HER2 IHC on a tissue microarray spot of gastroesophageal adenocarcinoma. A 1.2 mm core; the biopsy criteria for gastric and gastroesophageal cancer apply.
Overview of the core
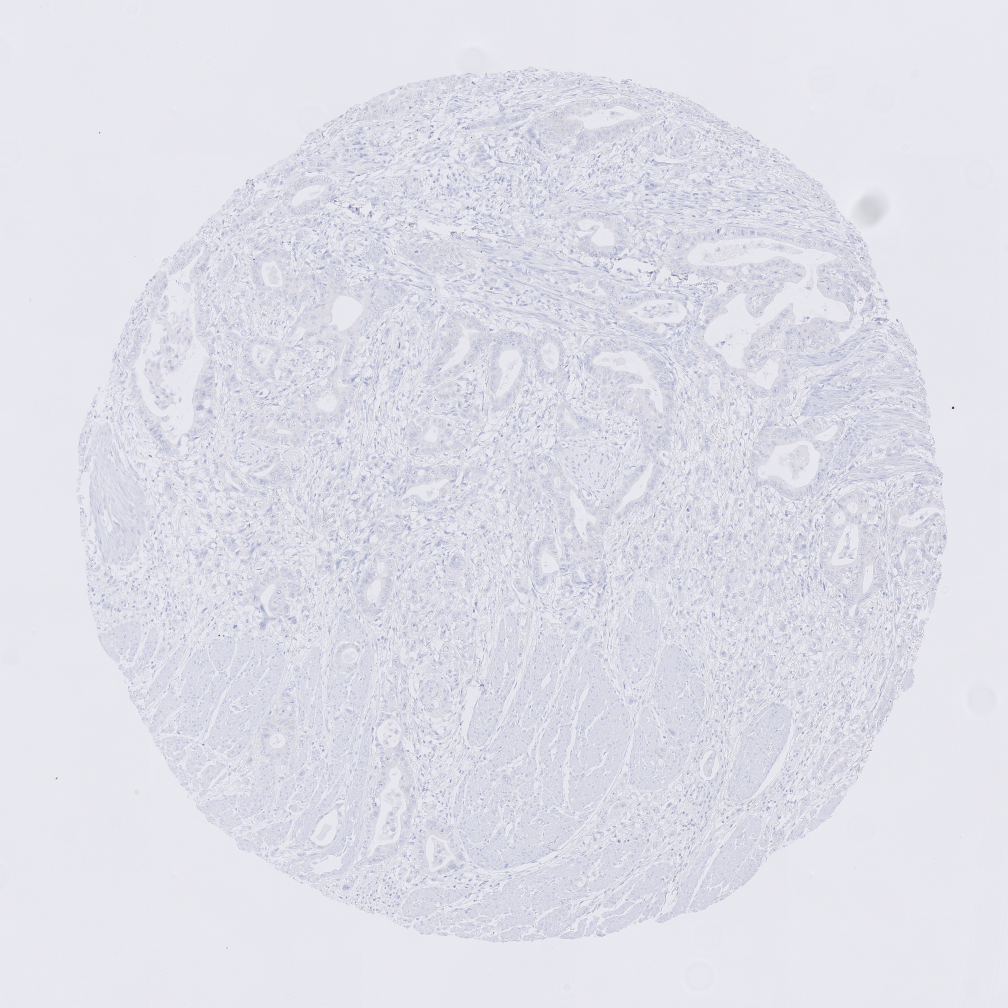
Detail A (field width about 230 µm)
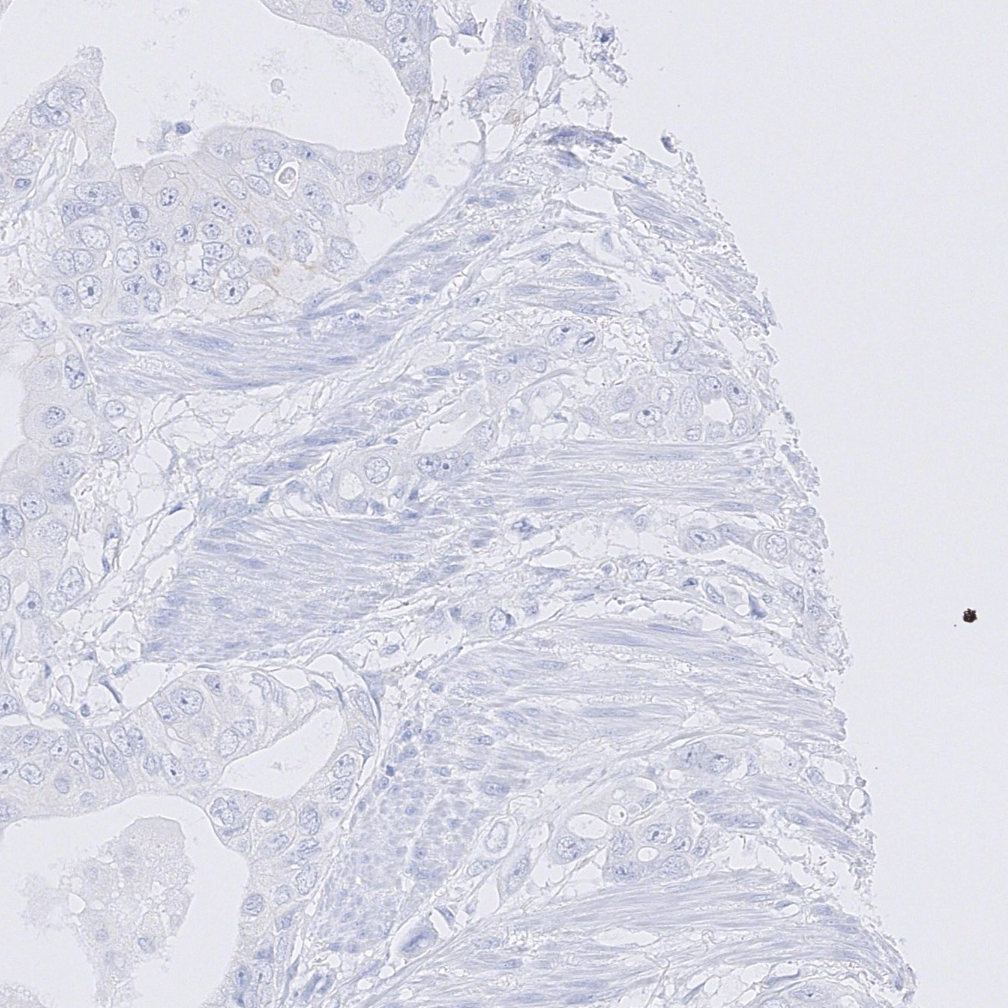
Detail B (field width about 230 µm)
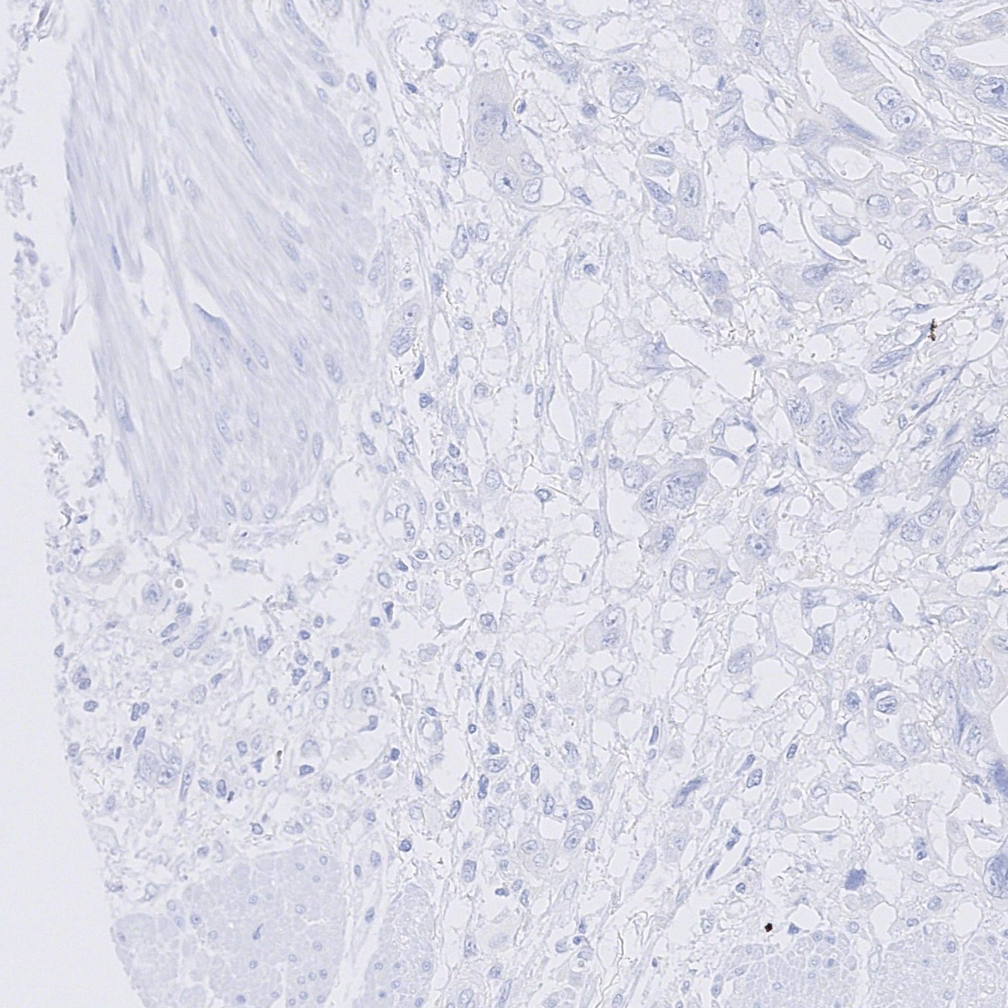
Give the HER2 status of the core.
The core is HER2-negative.